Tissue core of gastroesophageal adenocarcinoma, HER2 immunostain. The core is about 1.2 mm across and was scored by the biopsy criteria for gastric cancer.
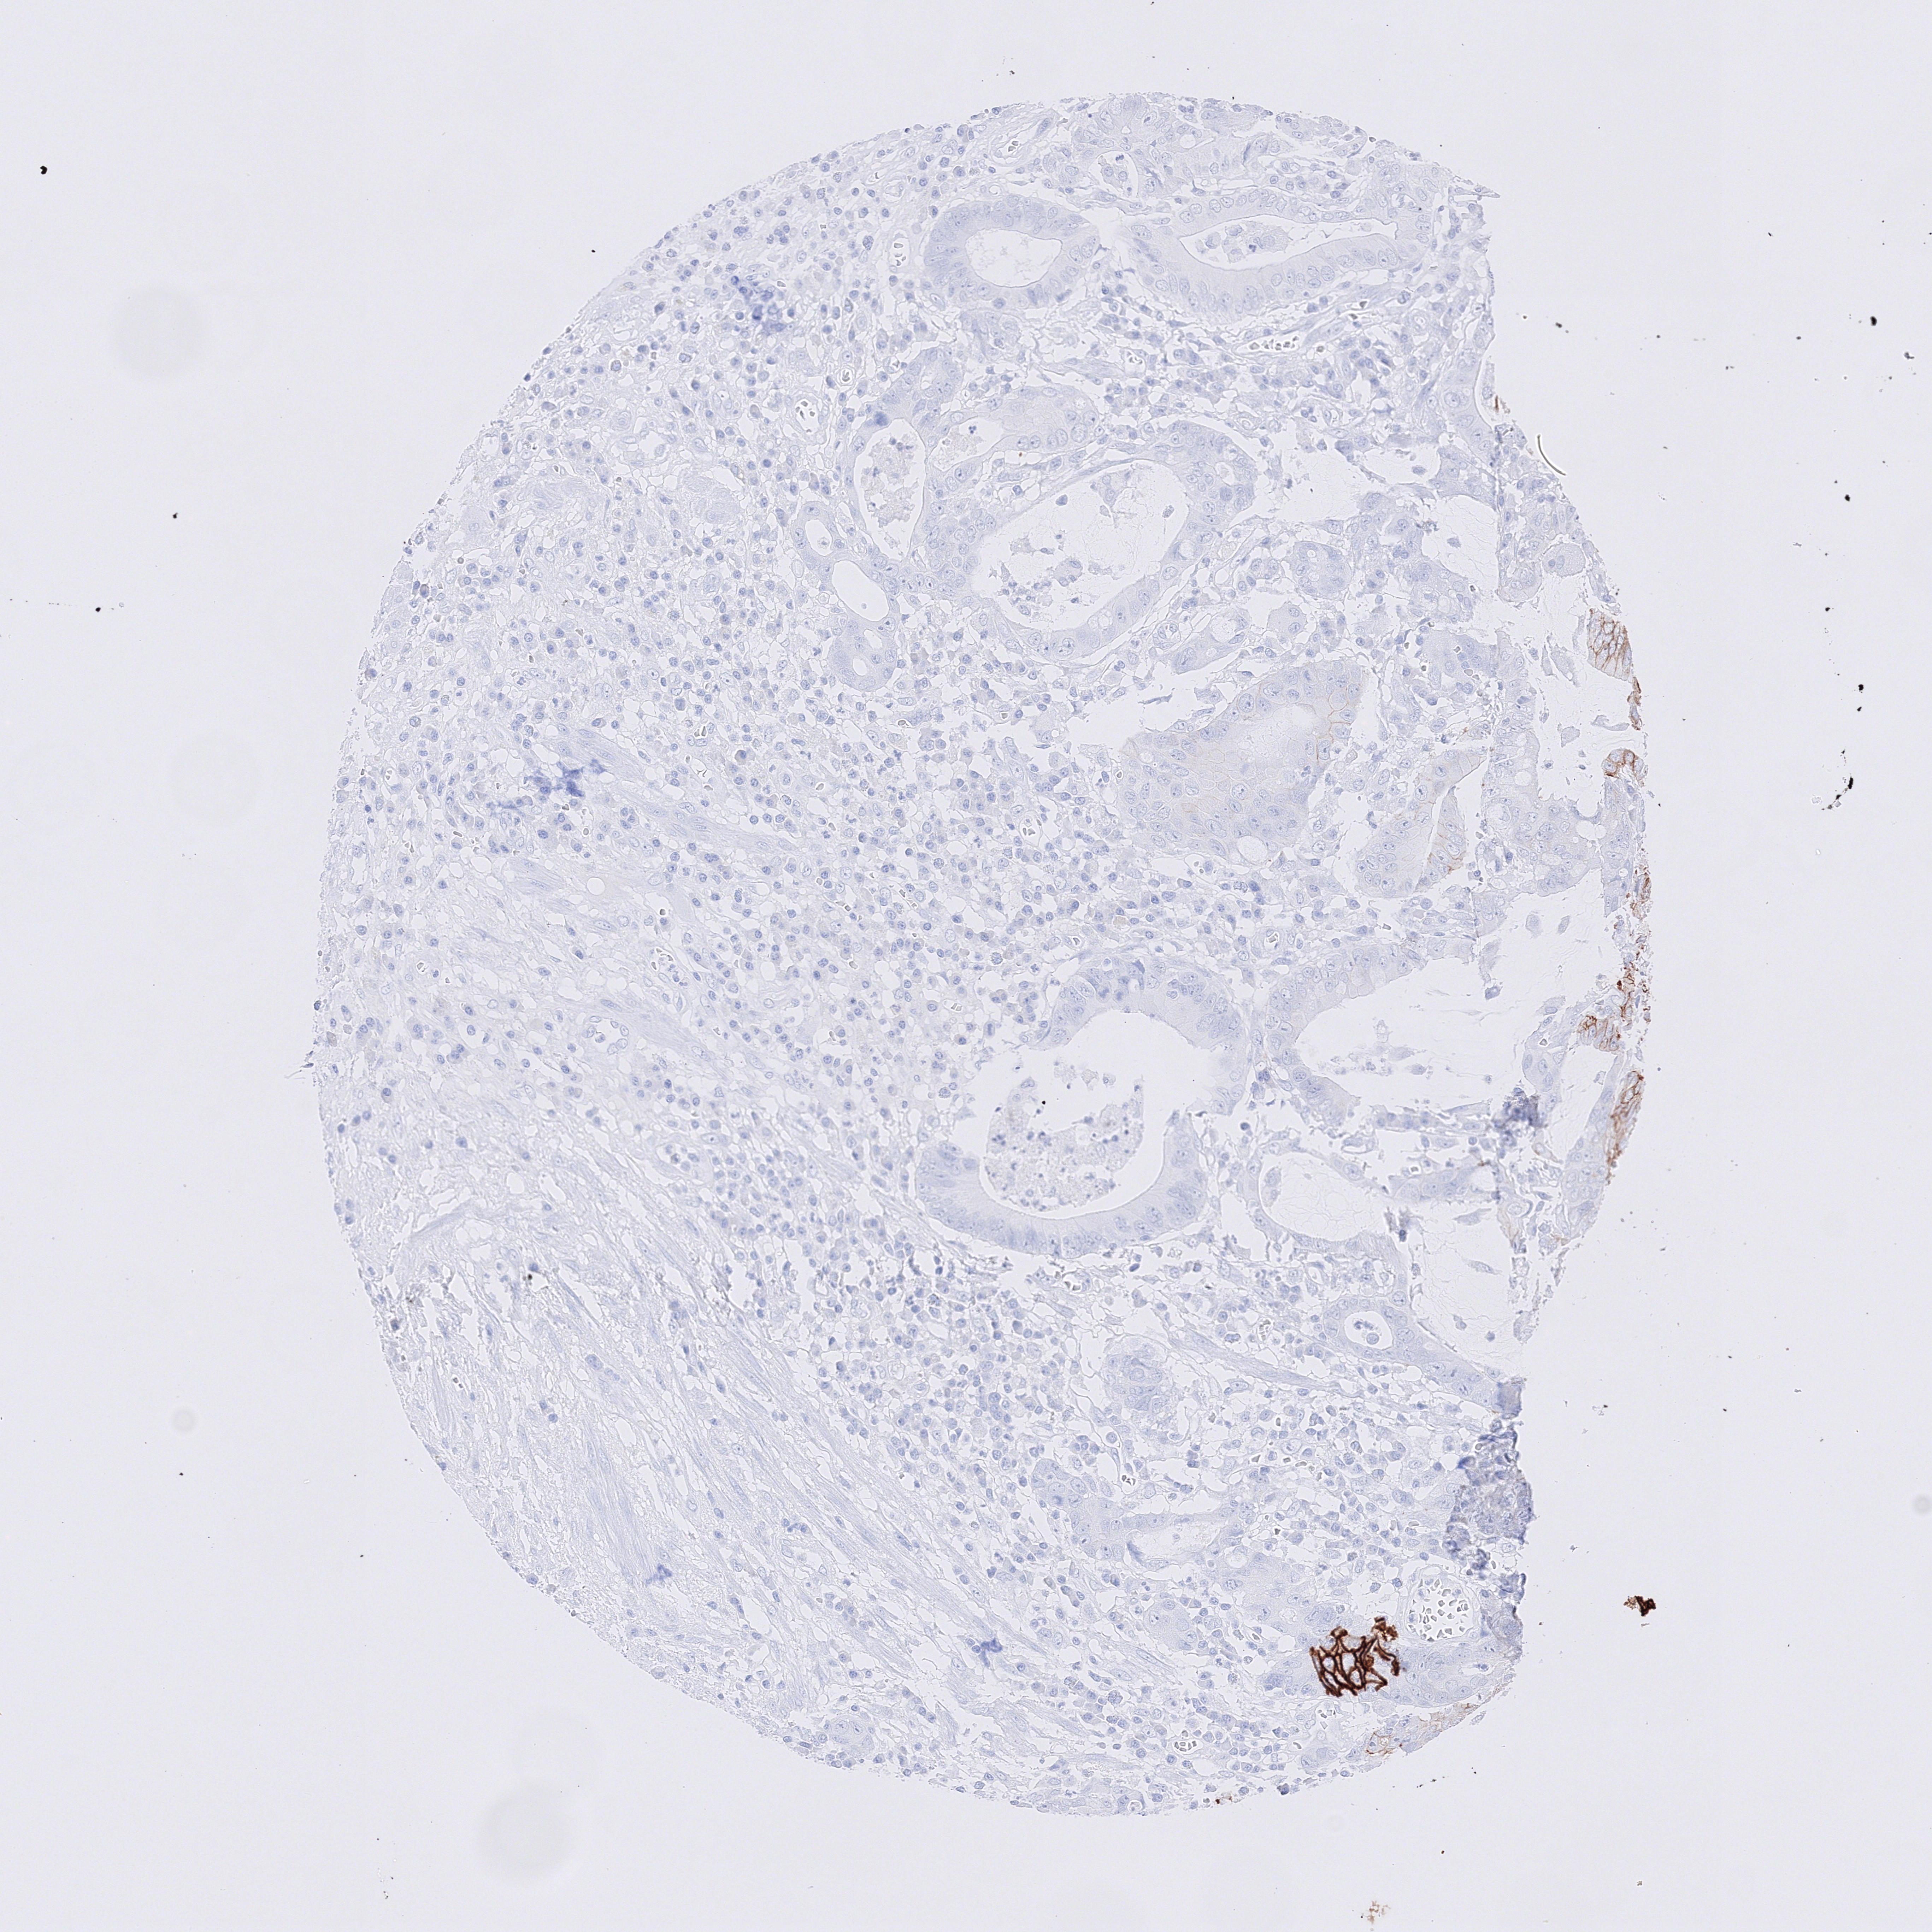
IHC score: 3+
Interpretation: positive